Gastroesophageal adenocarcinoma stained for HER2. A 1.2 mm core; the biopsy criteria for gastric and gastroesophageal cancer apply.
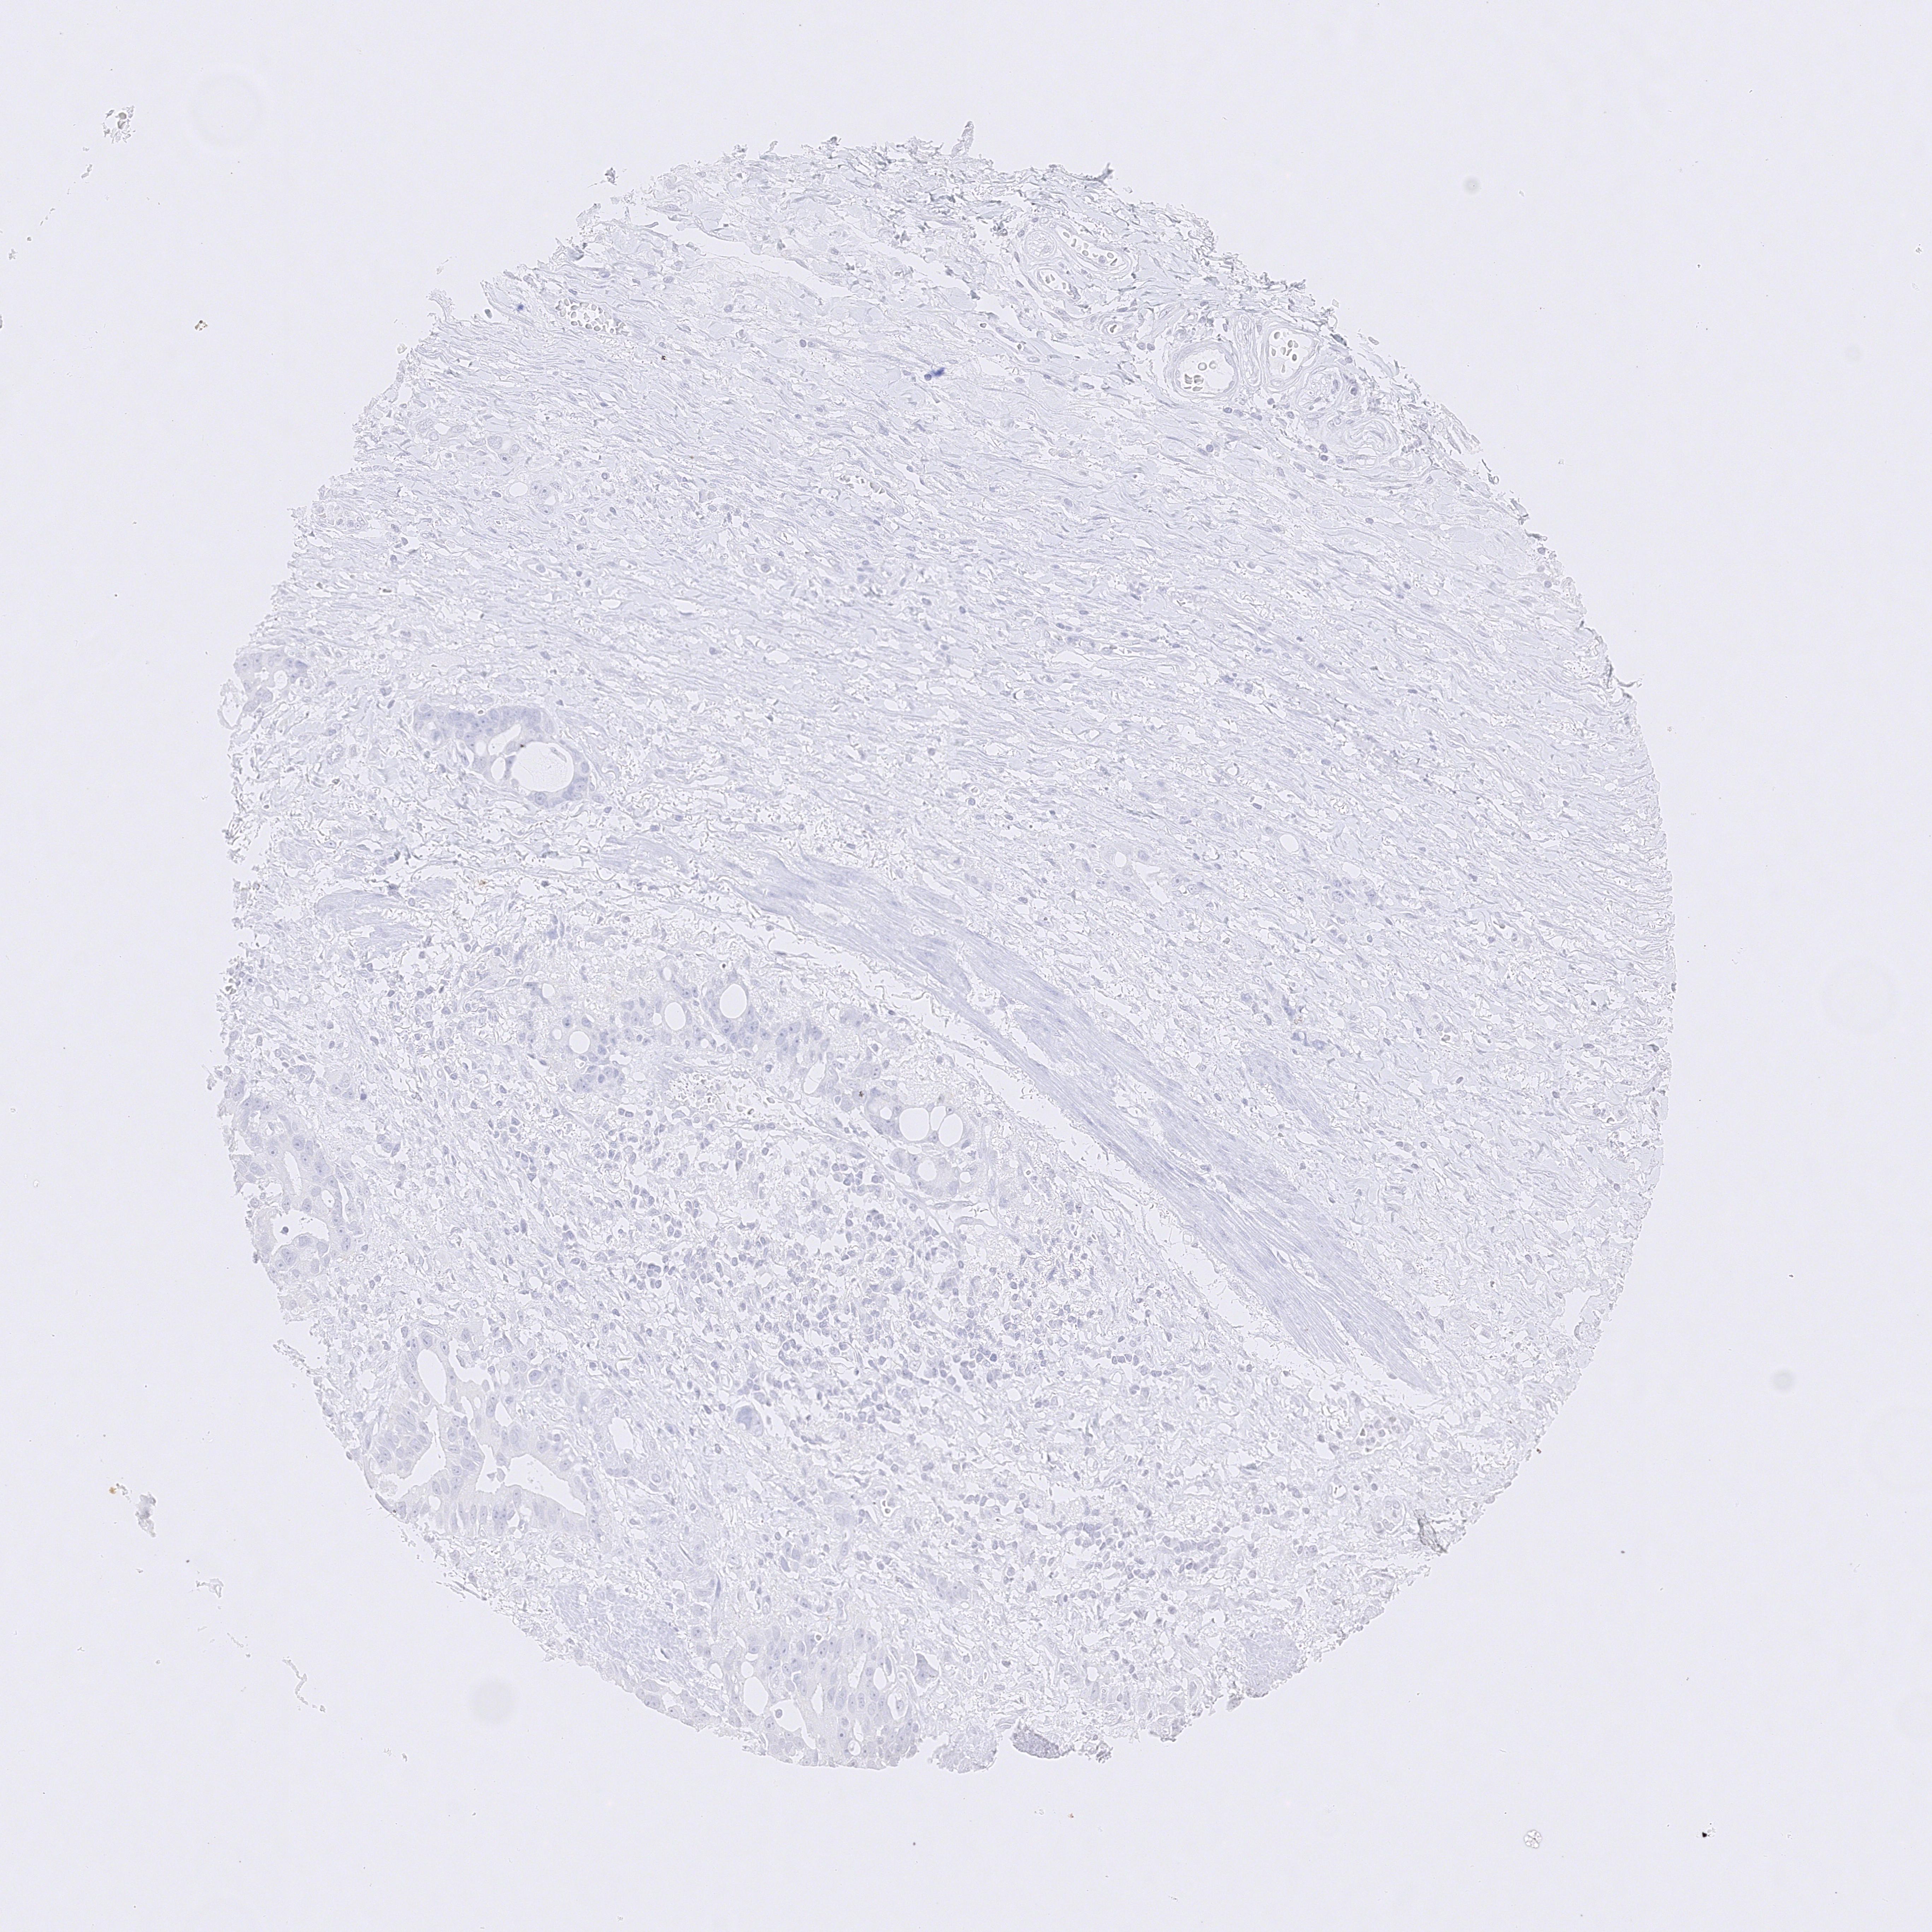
Score 0, which is negative.